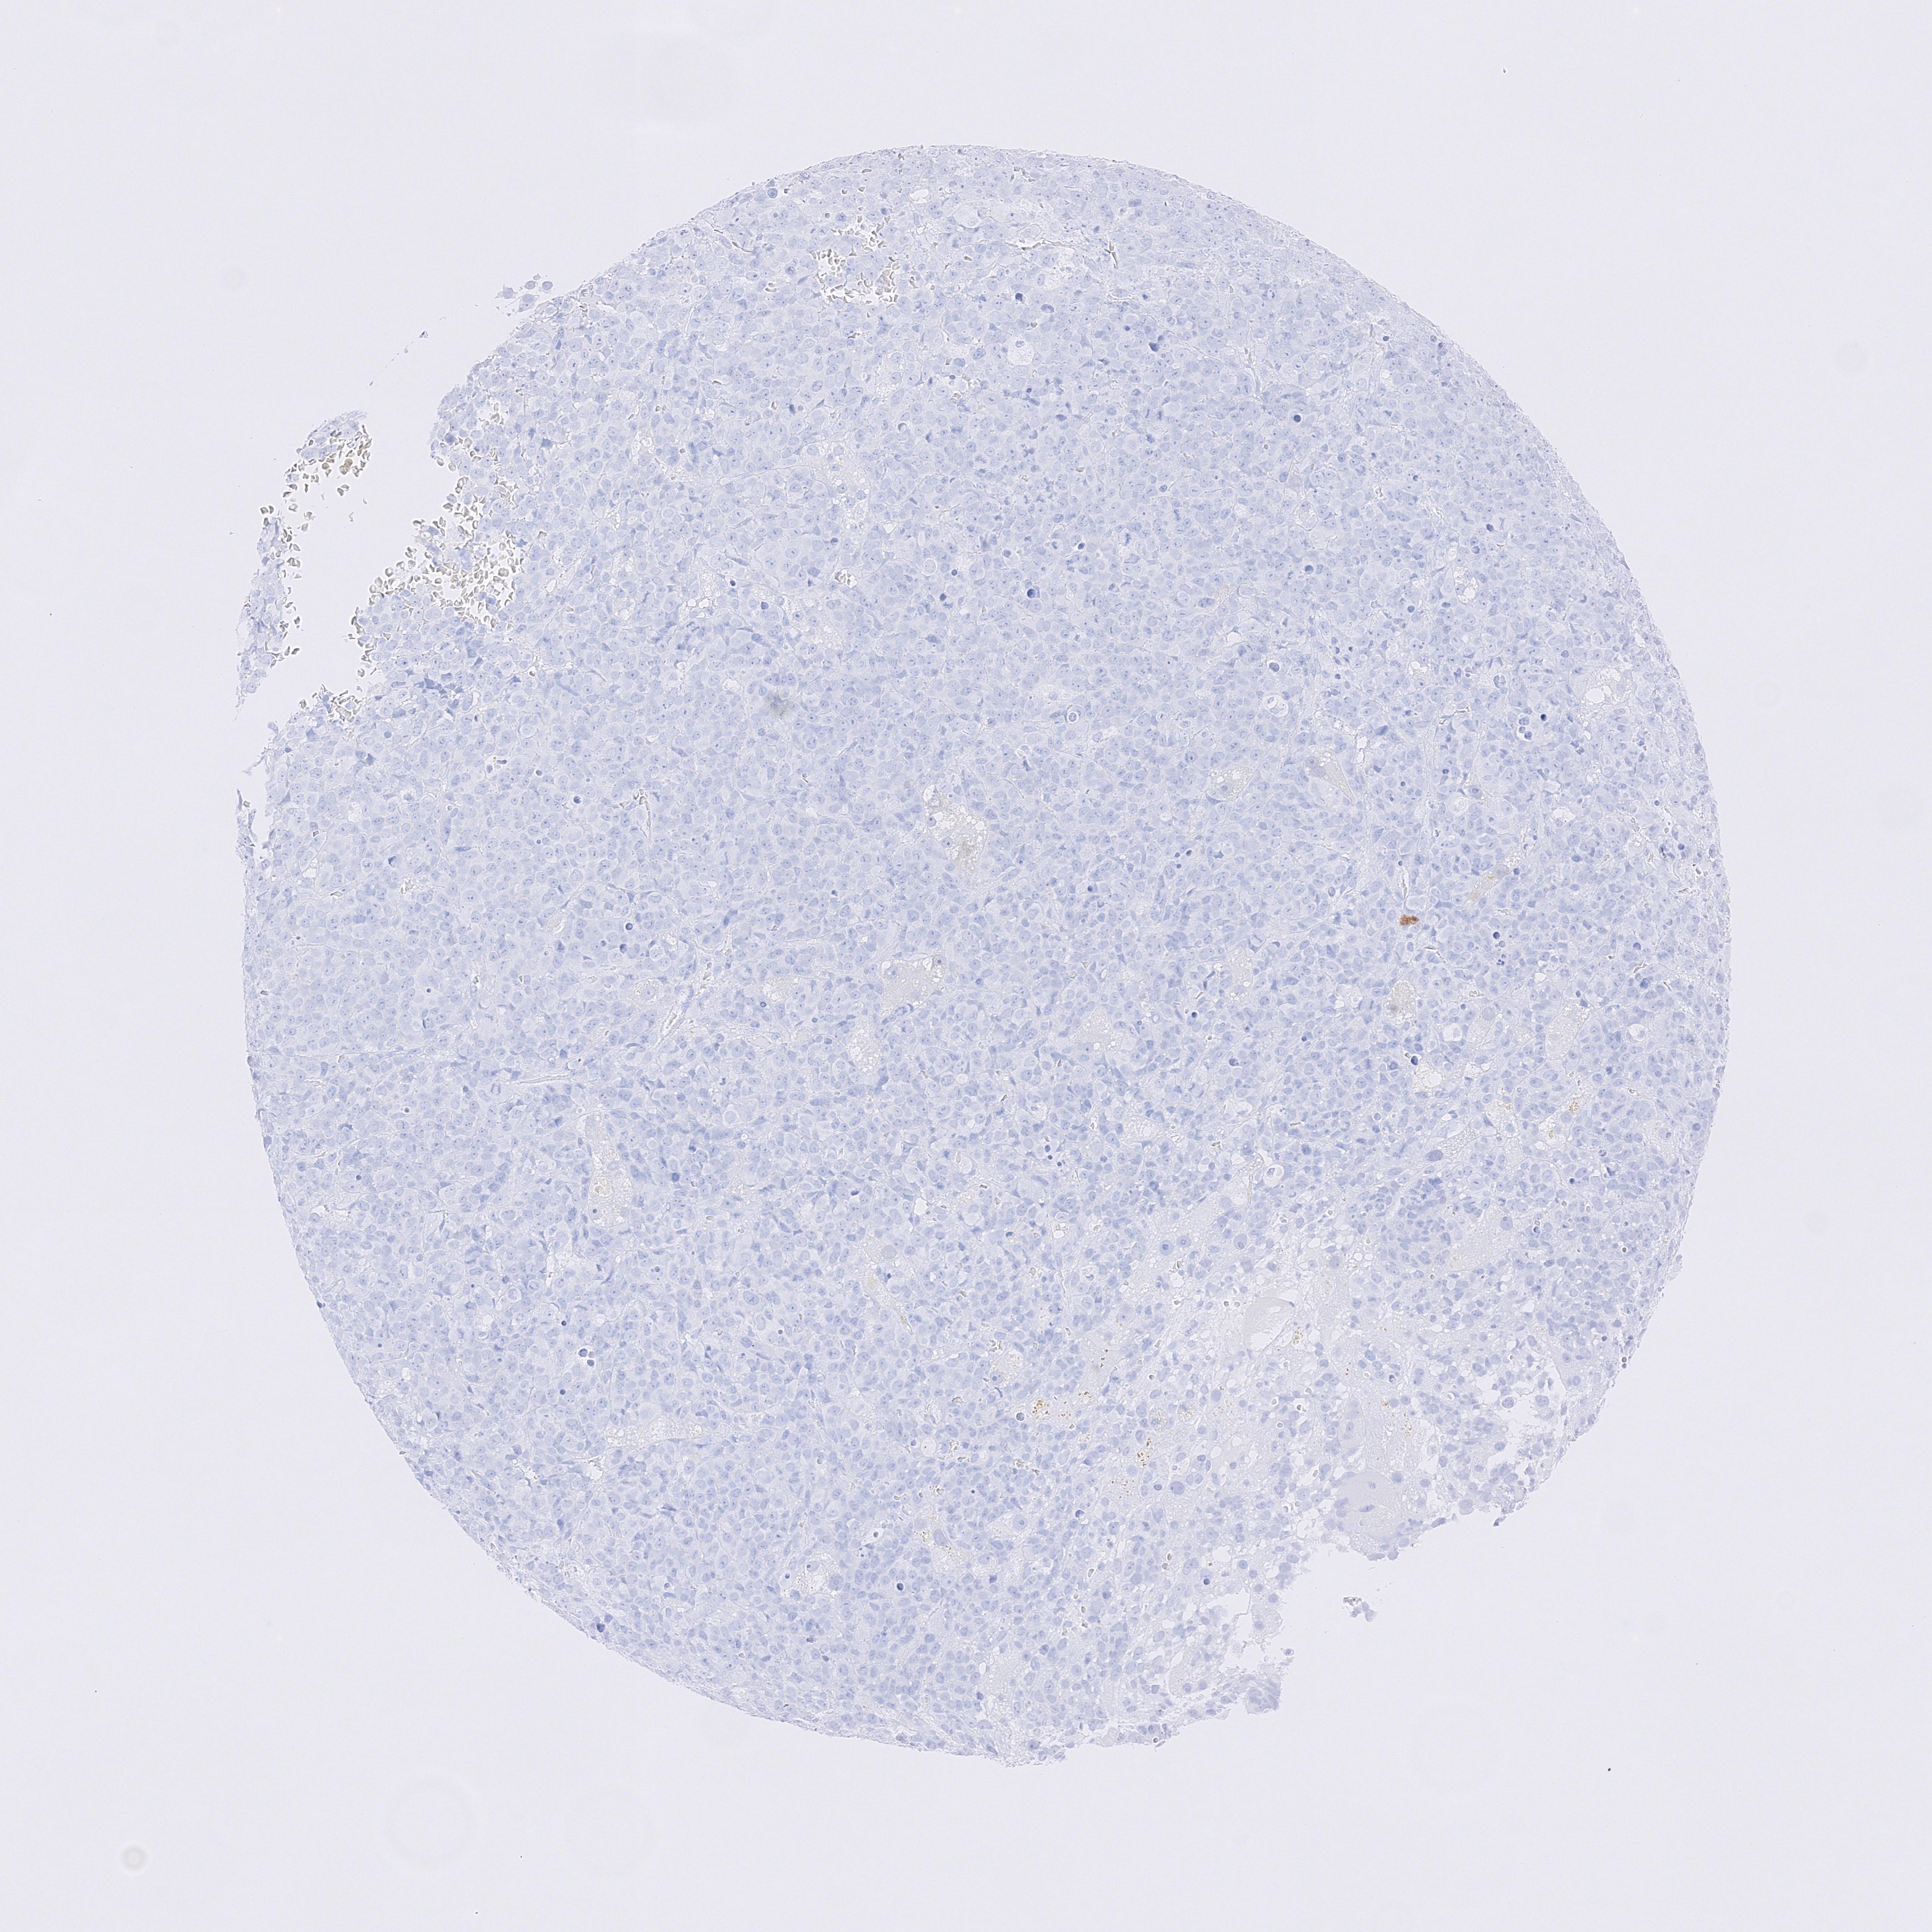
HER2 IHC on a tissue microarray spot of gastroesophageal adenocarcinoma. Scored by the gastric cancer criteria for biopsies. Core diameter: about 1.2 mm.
HER2 IHC score: 0 (negative).